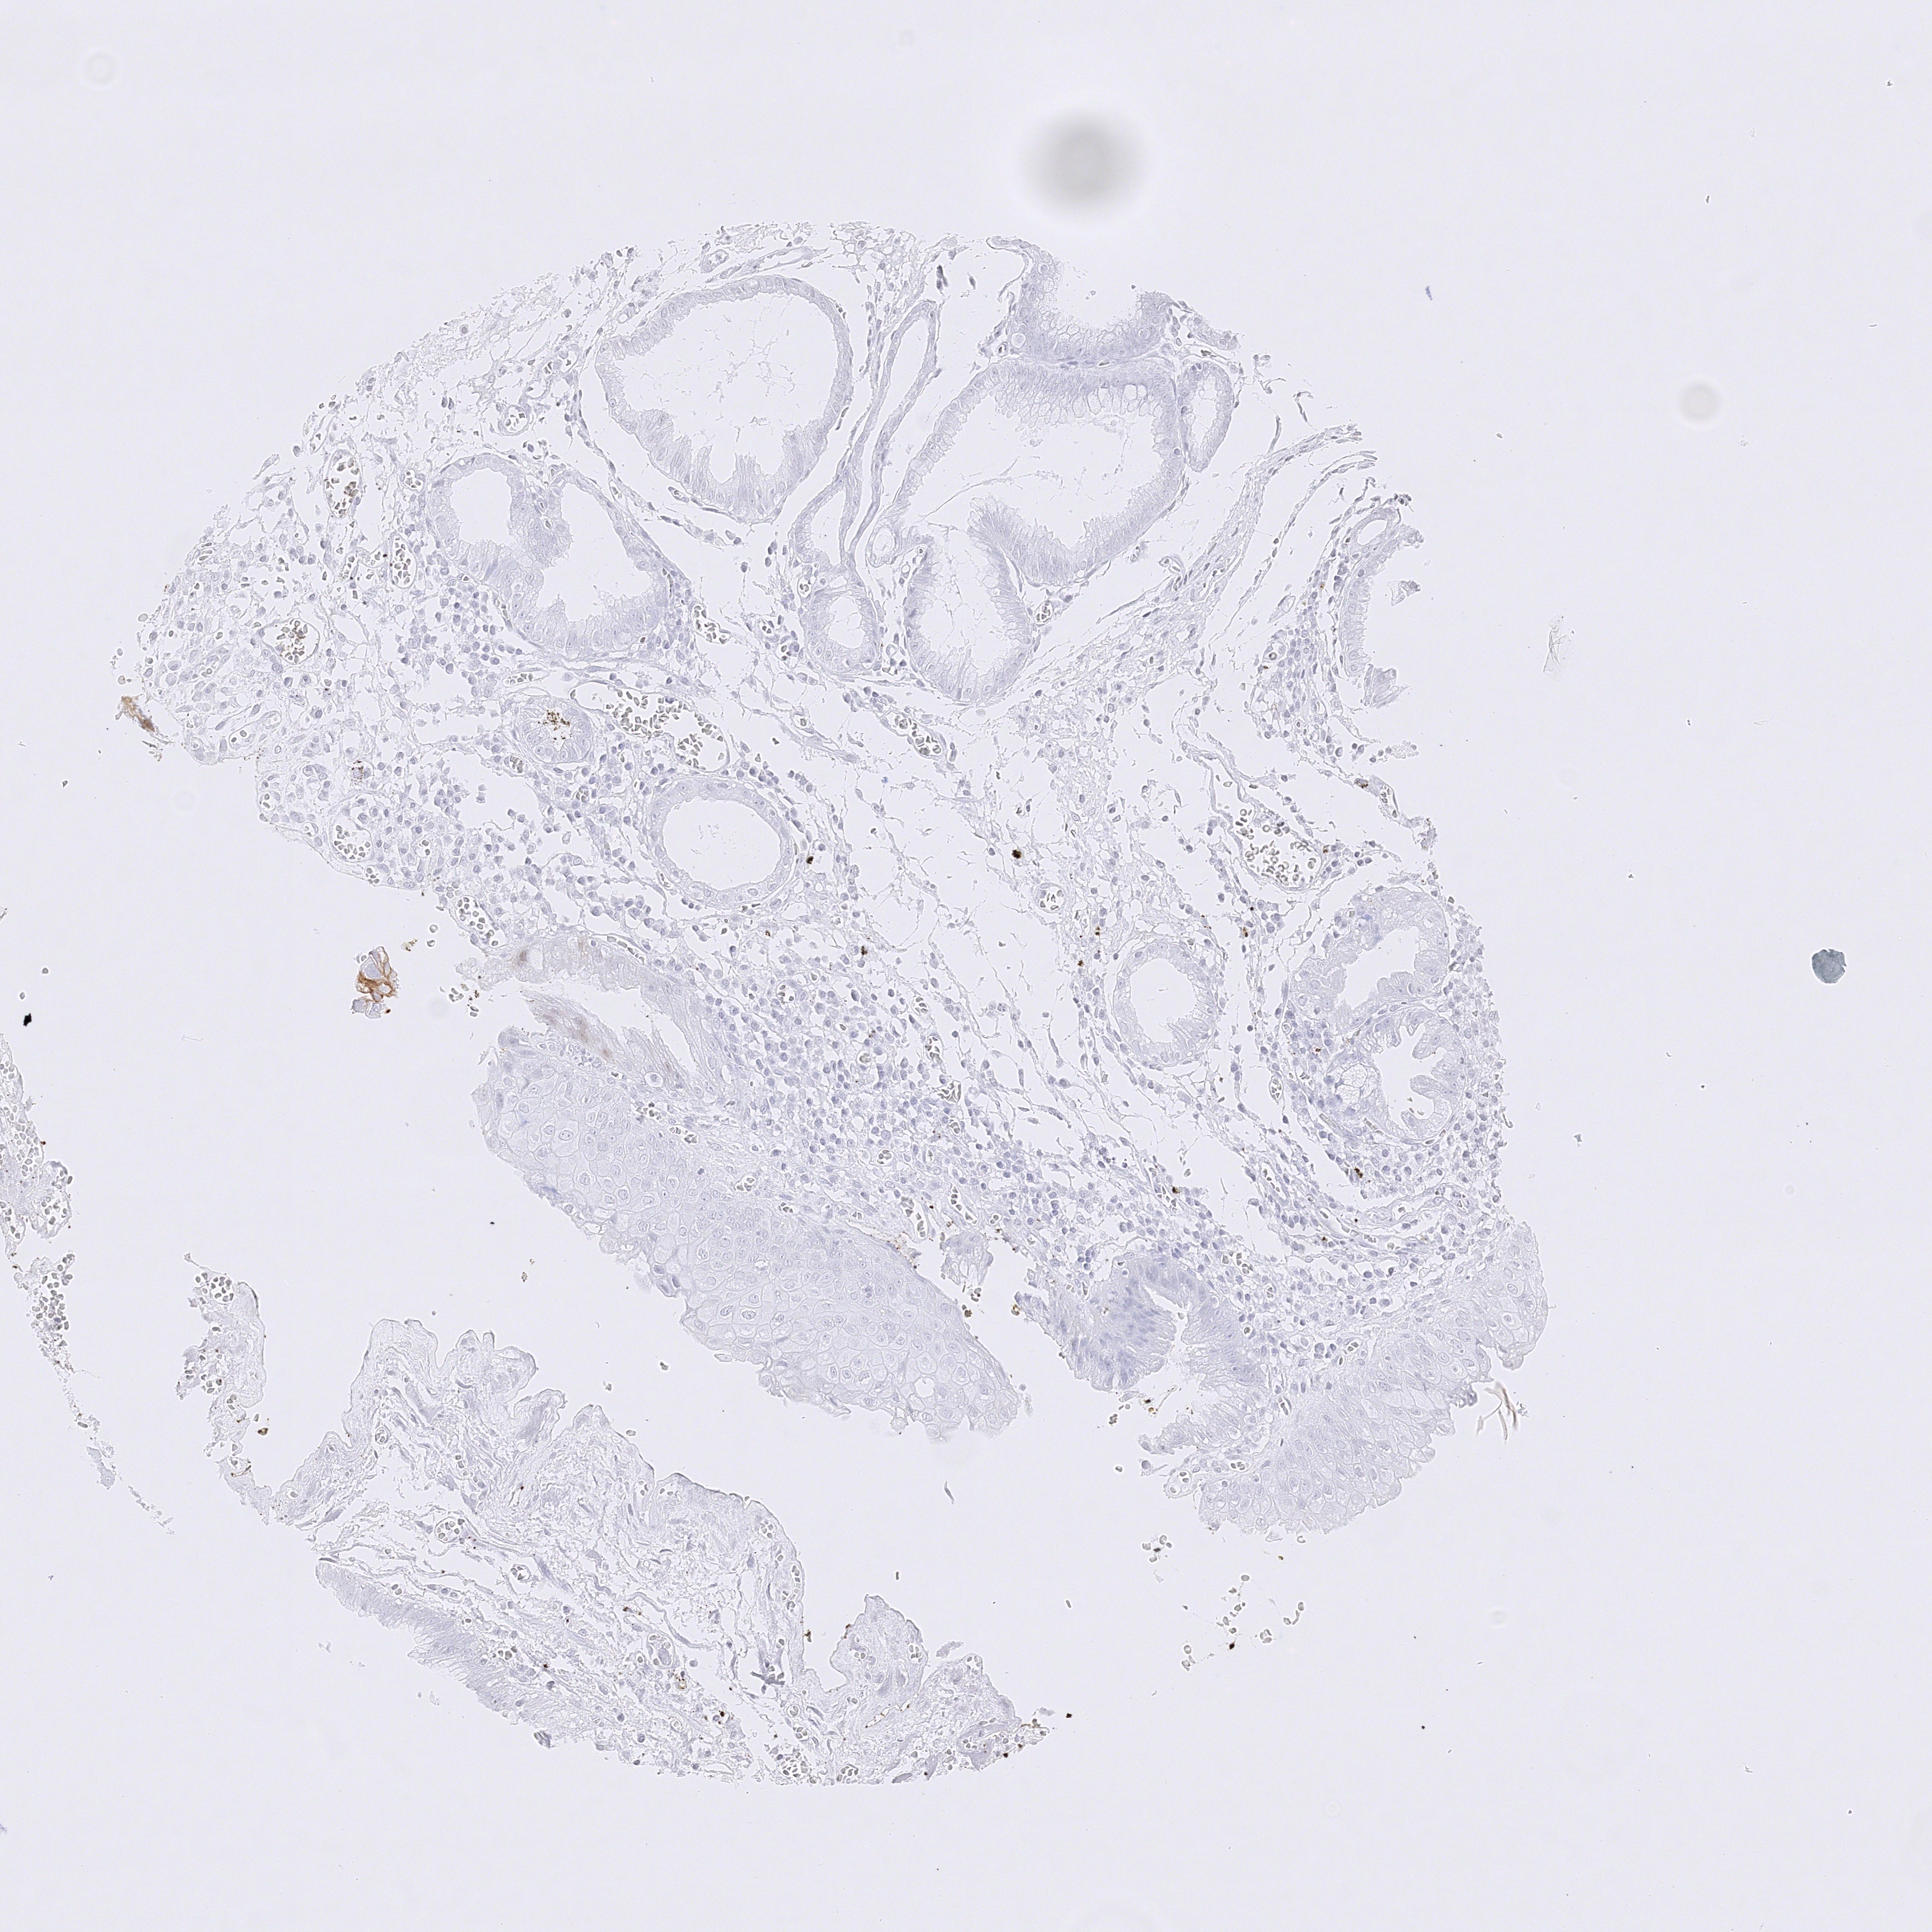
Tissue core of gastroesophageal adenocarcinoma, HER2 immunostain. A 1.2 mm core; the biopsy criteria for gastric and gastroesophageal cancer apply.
HER2 score: 0
Interpretation: negative